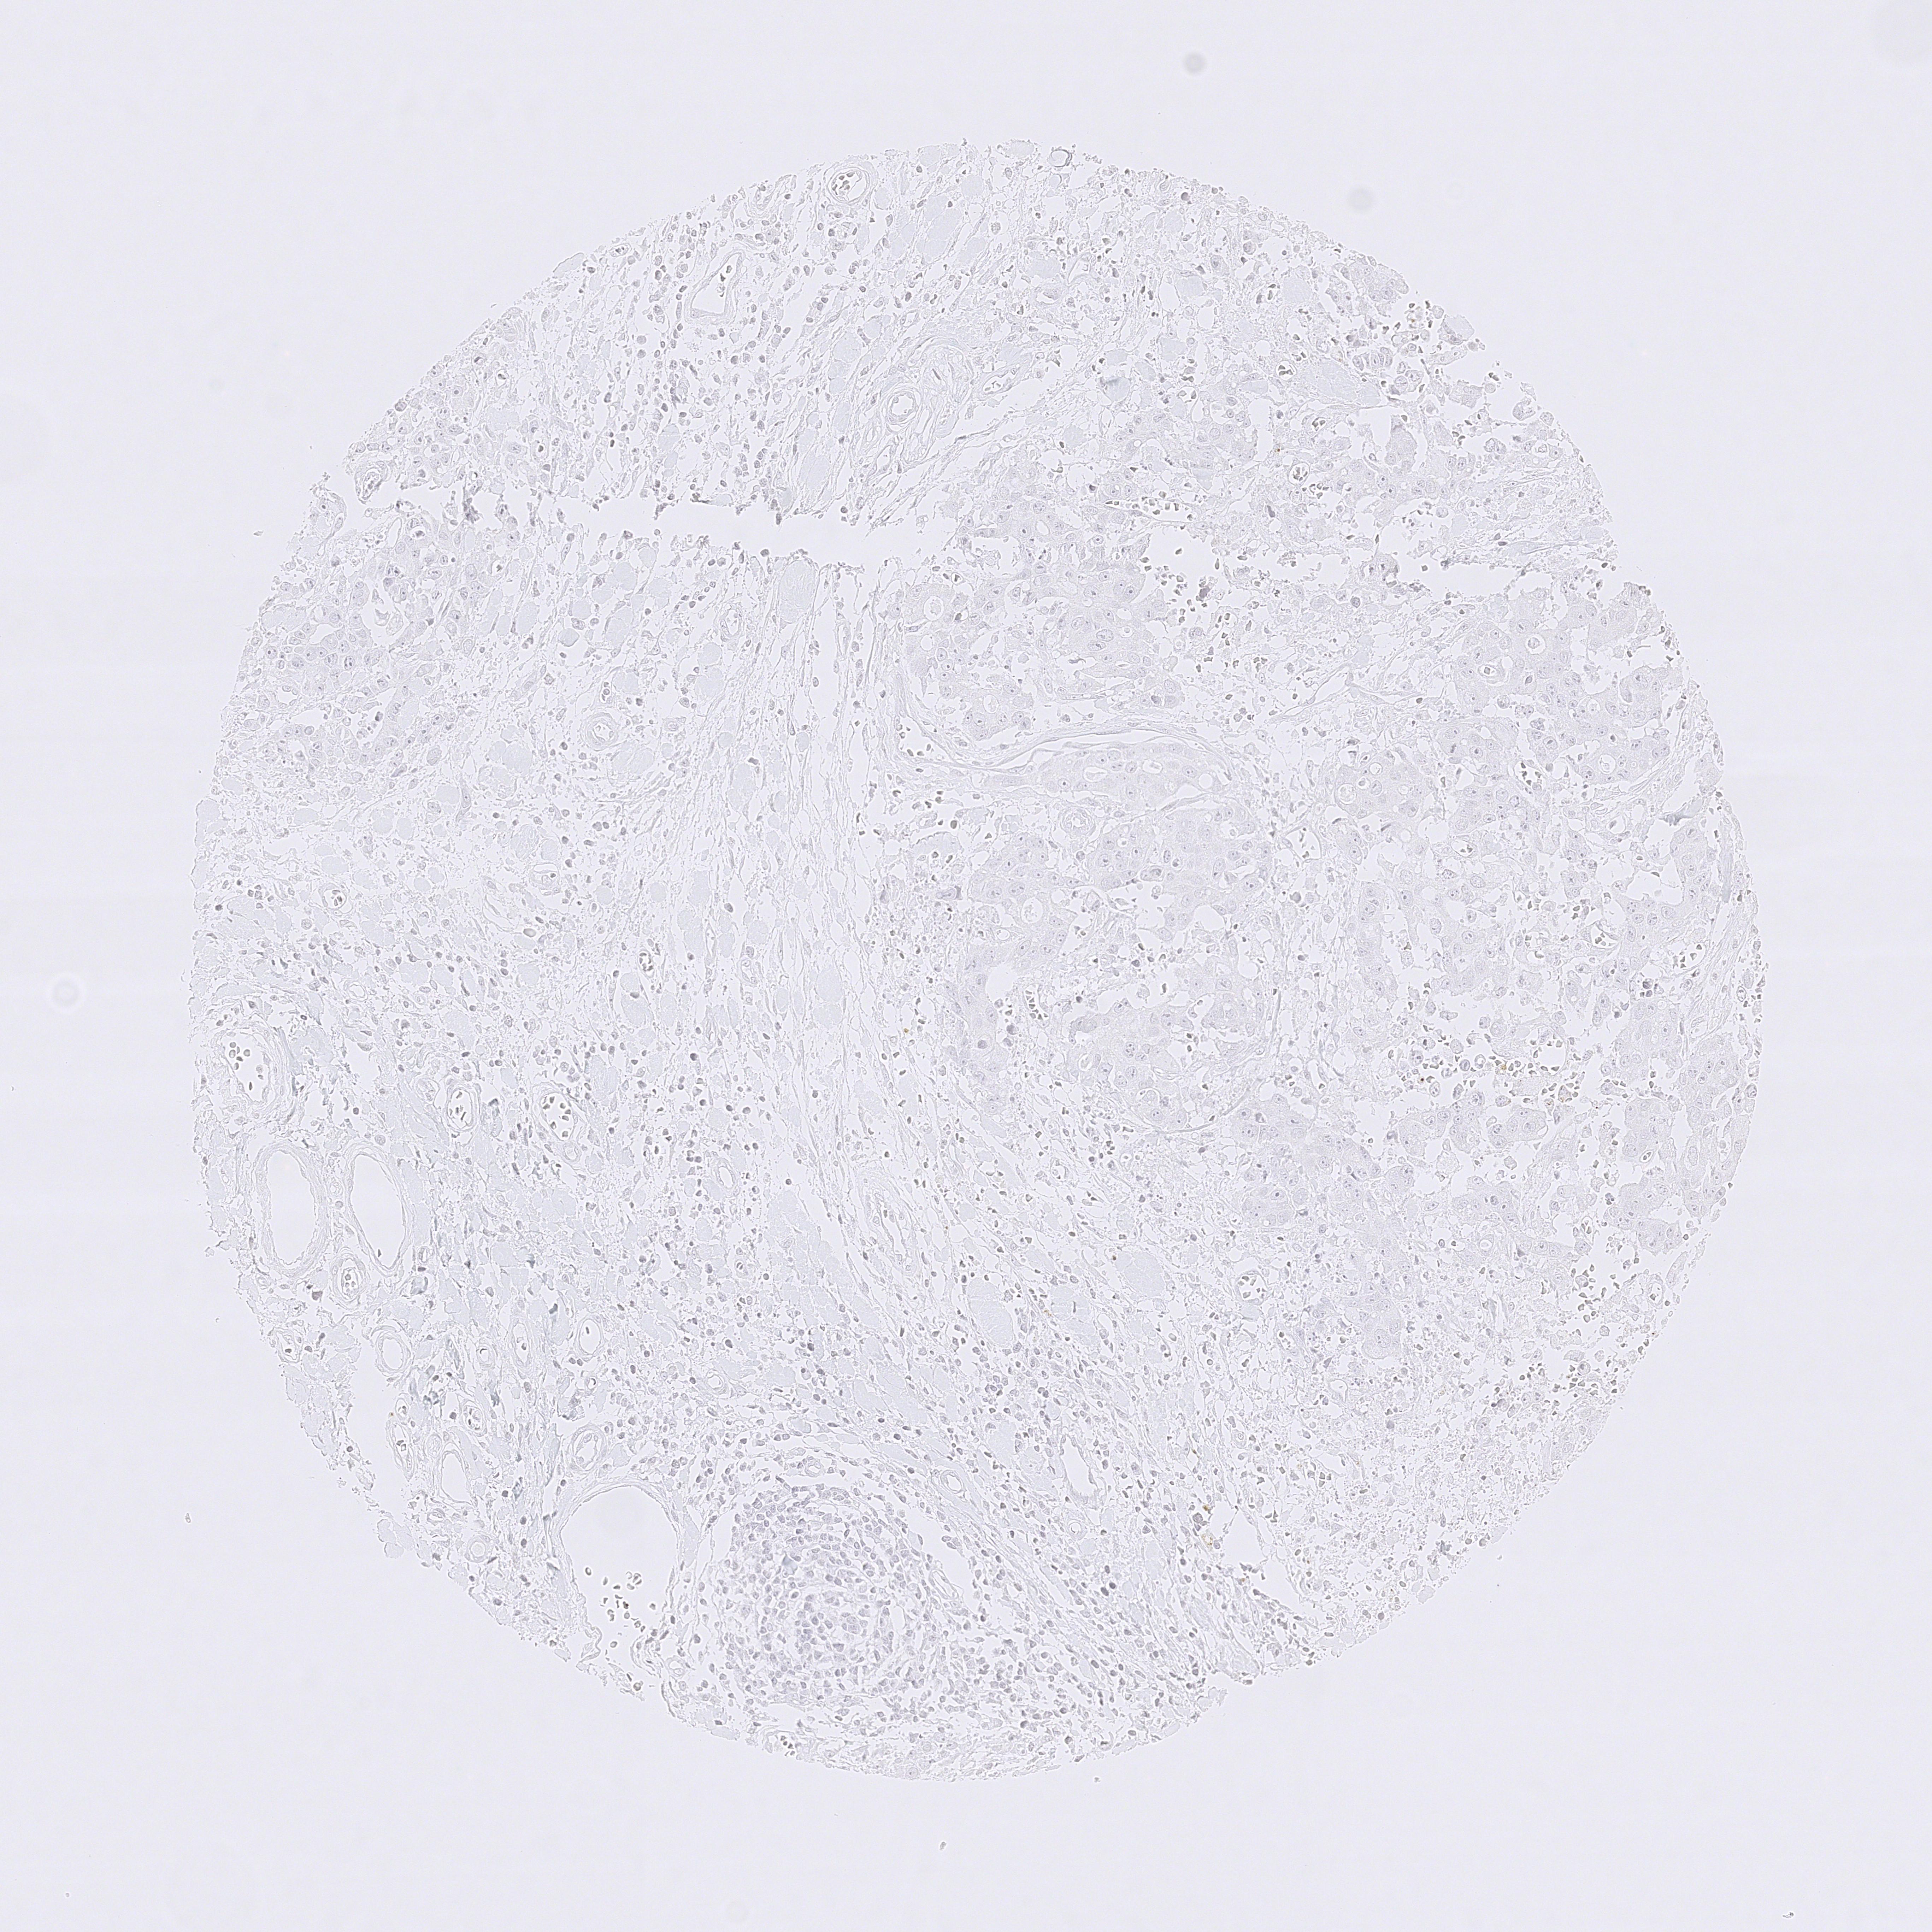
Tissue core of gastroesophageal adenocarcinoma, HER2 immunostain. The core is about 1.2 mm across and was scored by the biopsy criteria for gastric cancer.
HER2 score: 0
Interpretation: negative